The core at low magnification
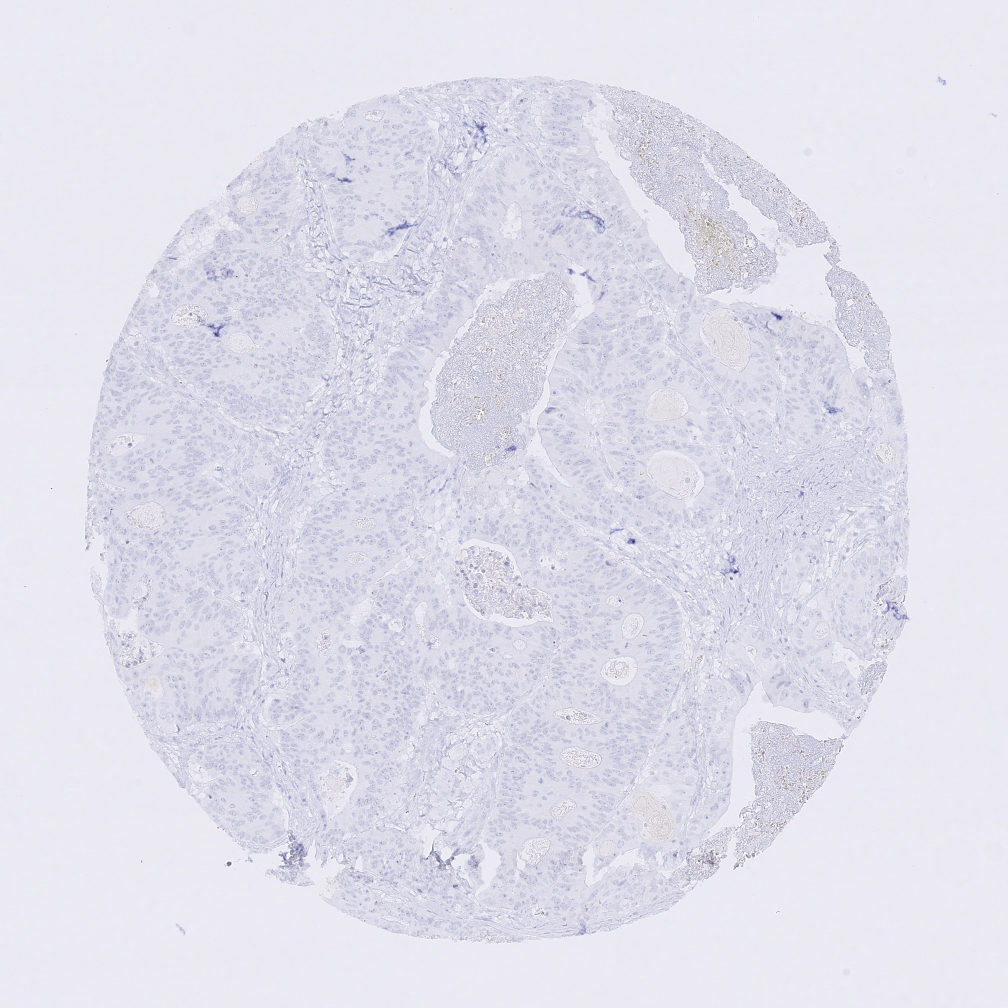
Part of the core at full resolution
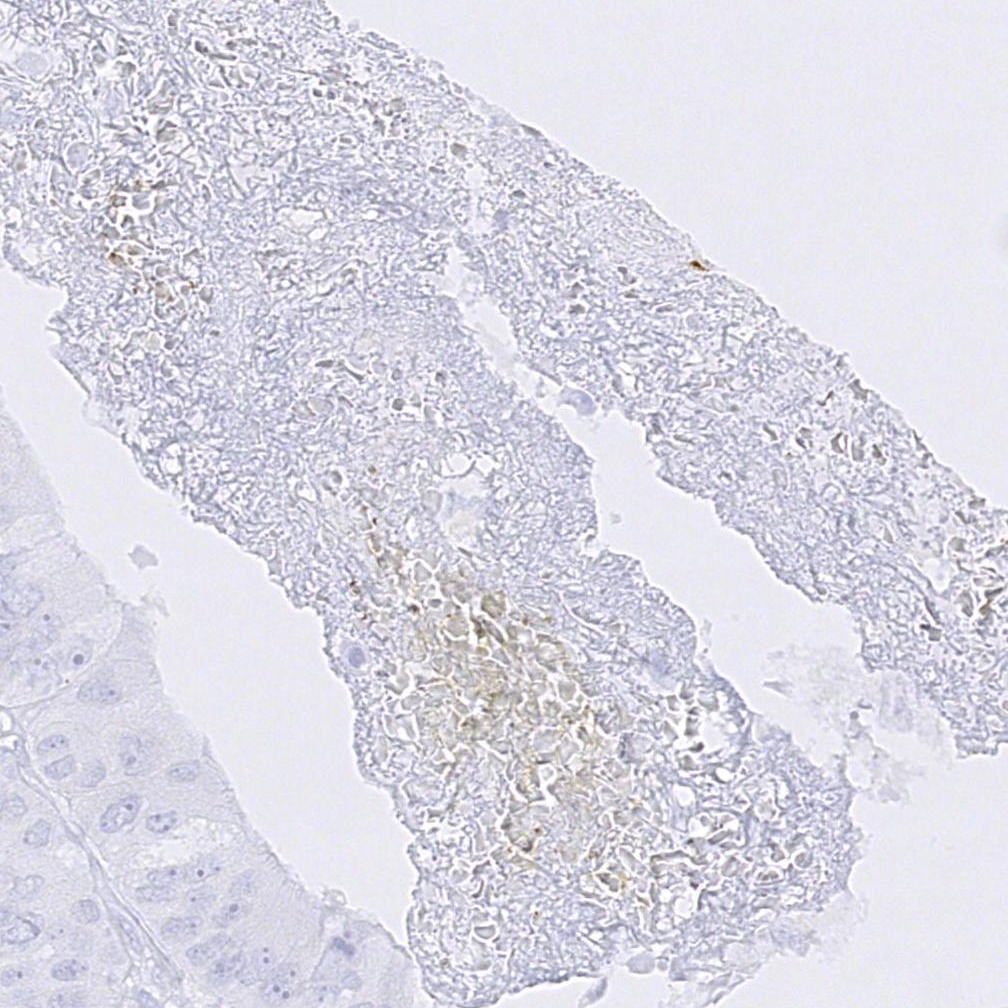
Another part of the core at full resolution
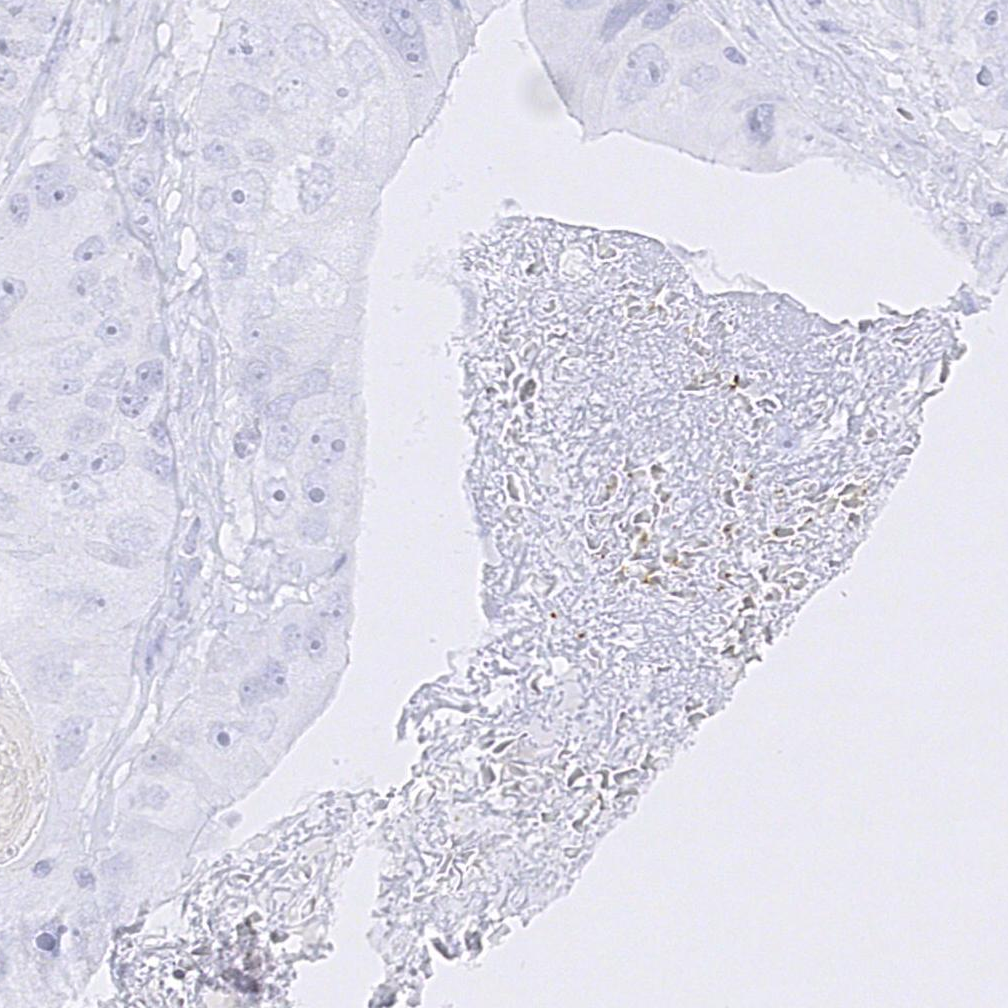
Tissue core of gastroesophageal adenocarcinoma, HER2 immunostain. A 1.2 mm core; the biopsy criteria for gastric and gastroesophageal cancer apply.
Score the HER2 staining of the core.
HER2 IHC score: 0, negative. This score means no group of 5 or more tumor cells with membrane staining.